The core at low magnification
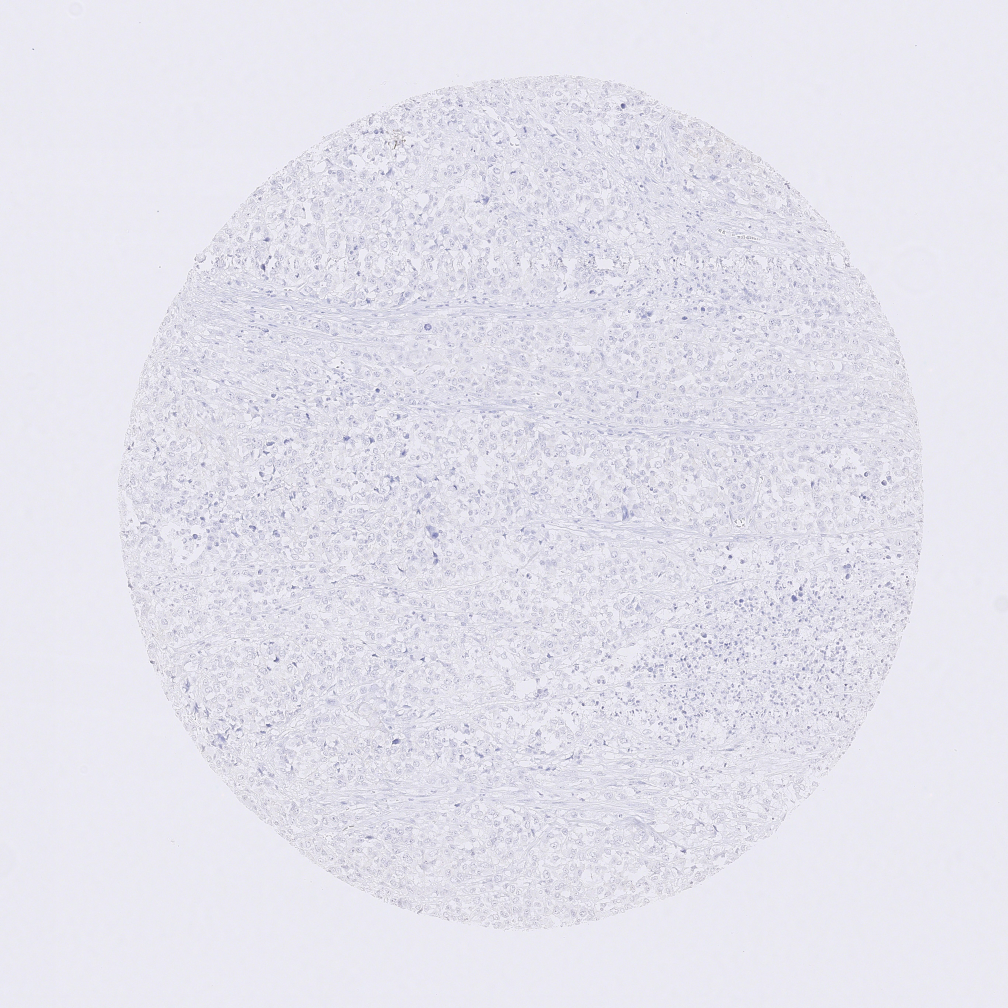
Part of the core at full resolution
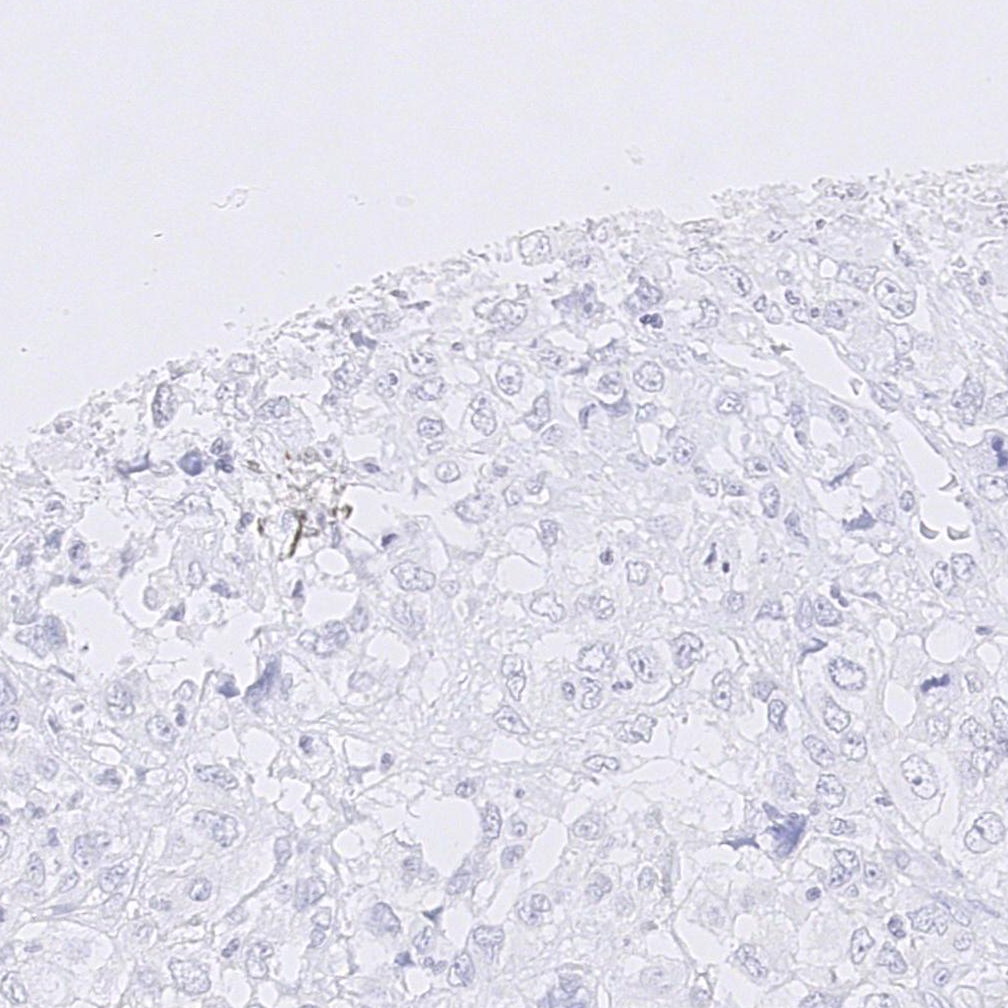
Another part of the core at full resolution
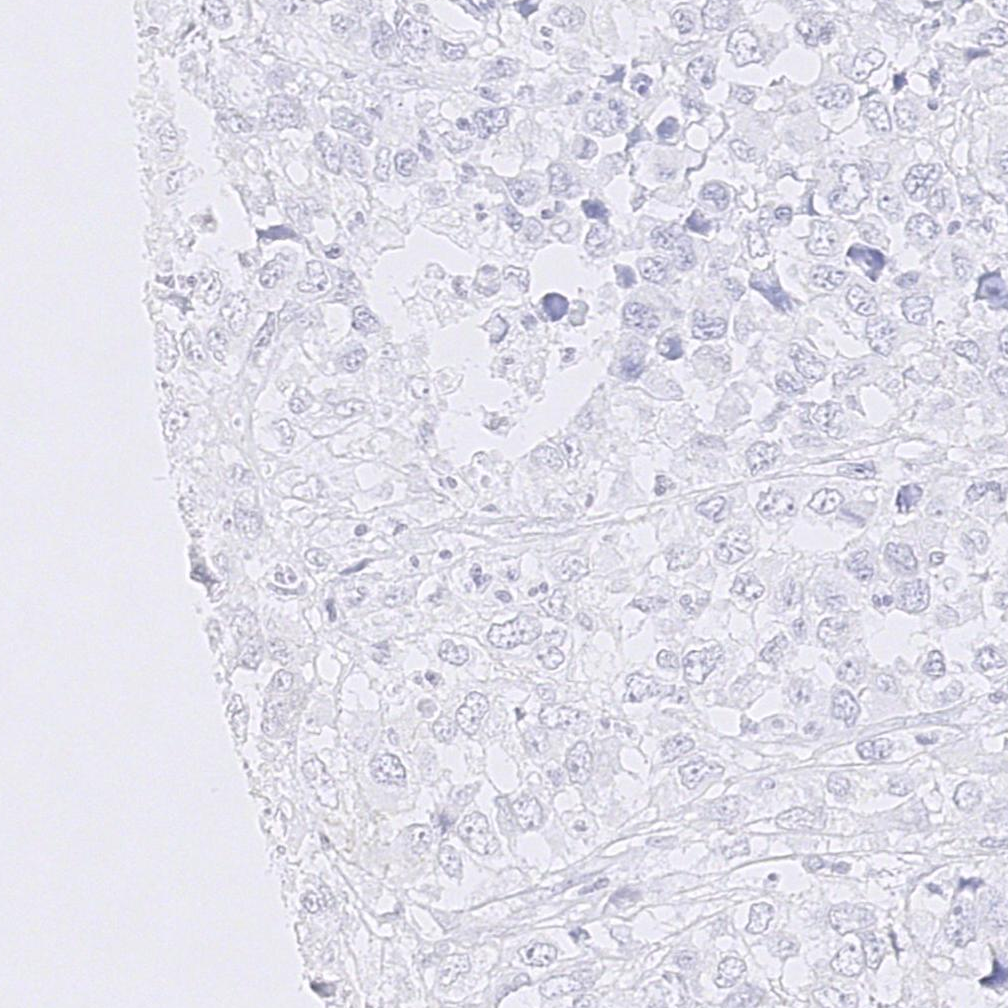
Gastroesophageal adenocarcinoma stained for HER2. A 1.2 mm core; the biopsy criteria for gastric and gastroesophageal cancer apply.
IHC score: 0
Interpretation: negative